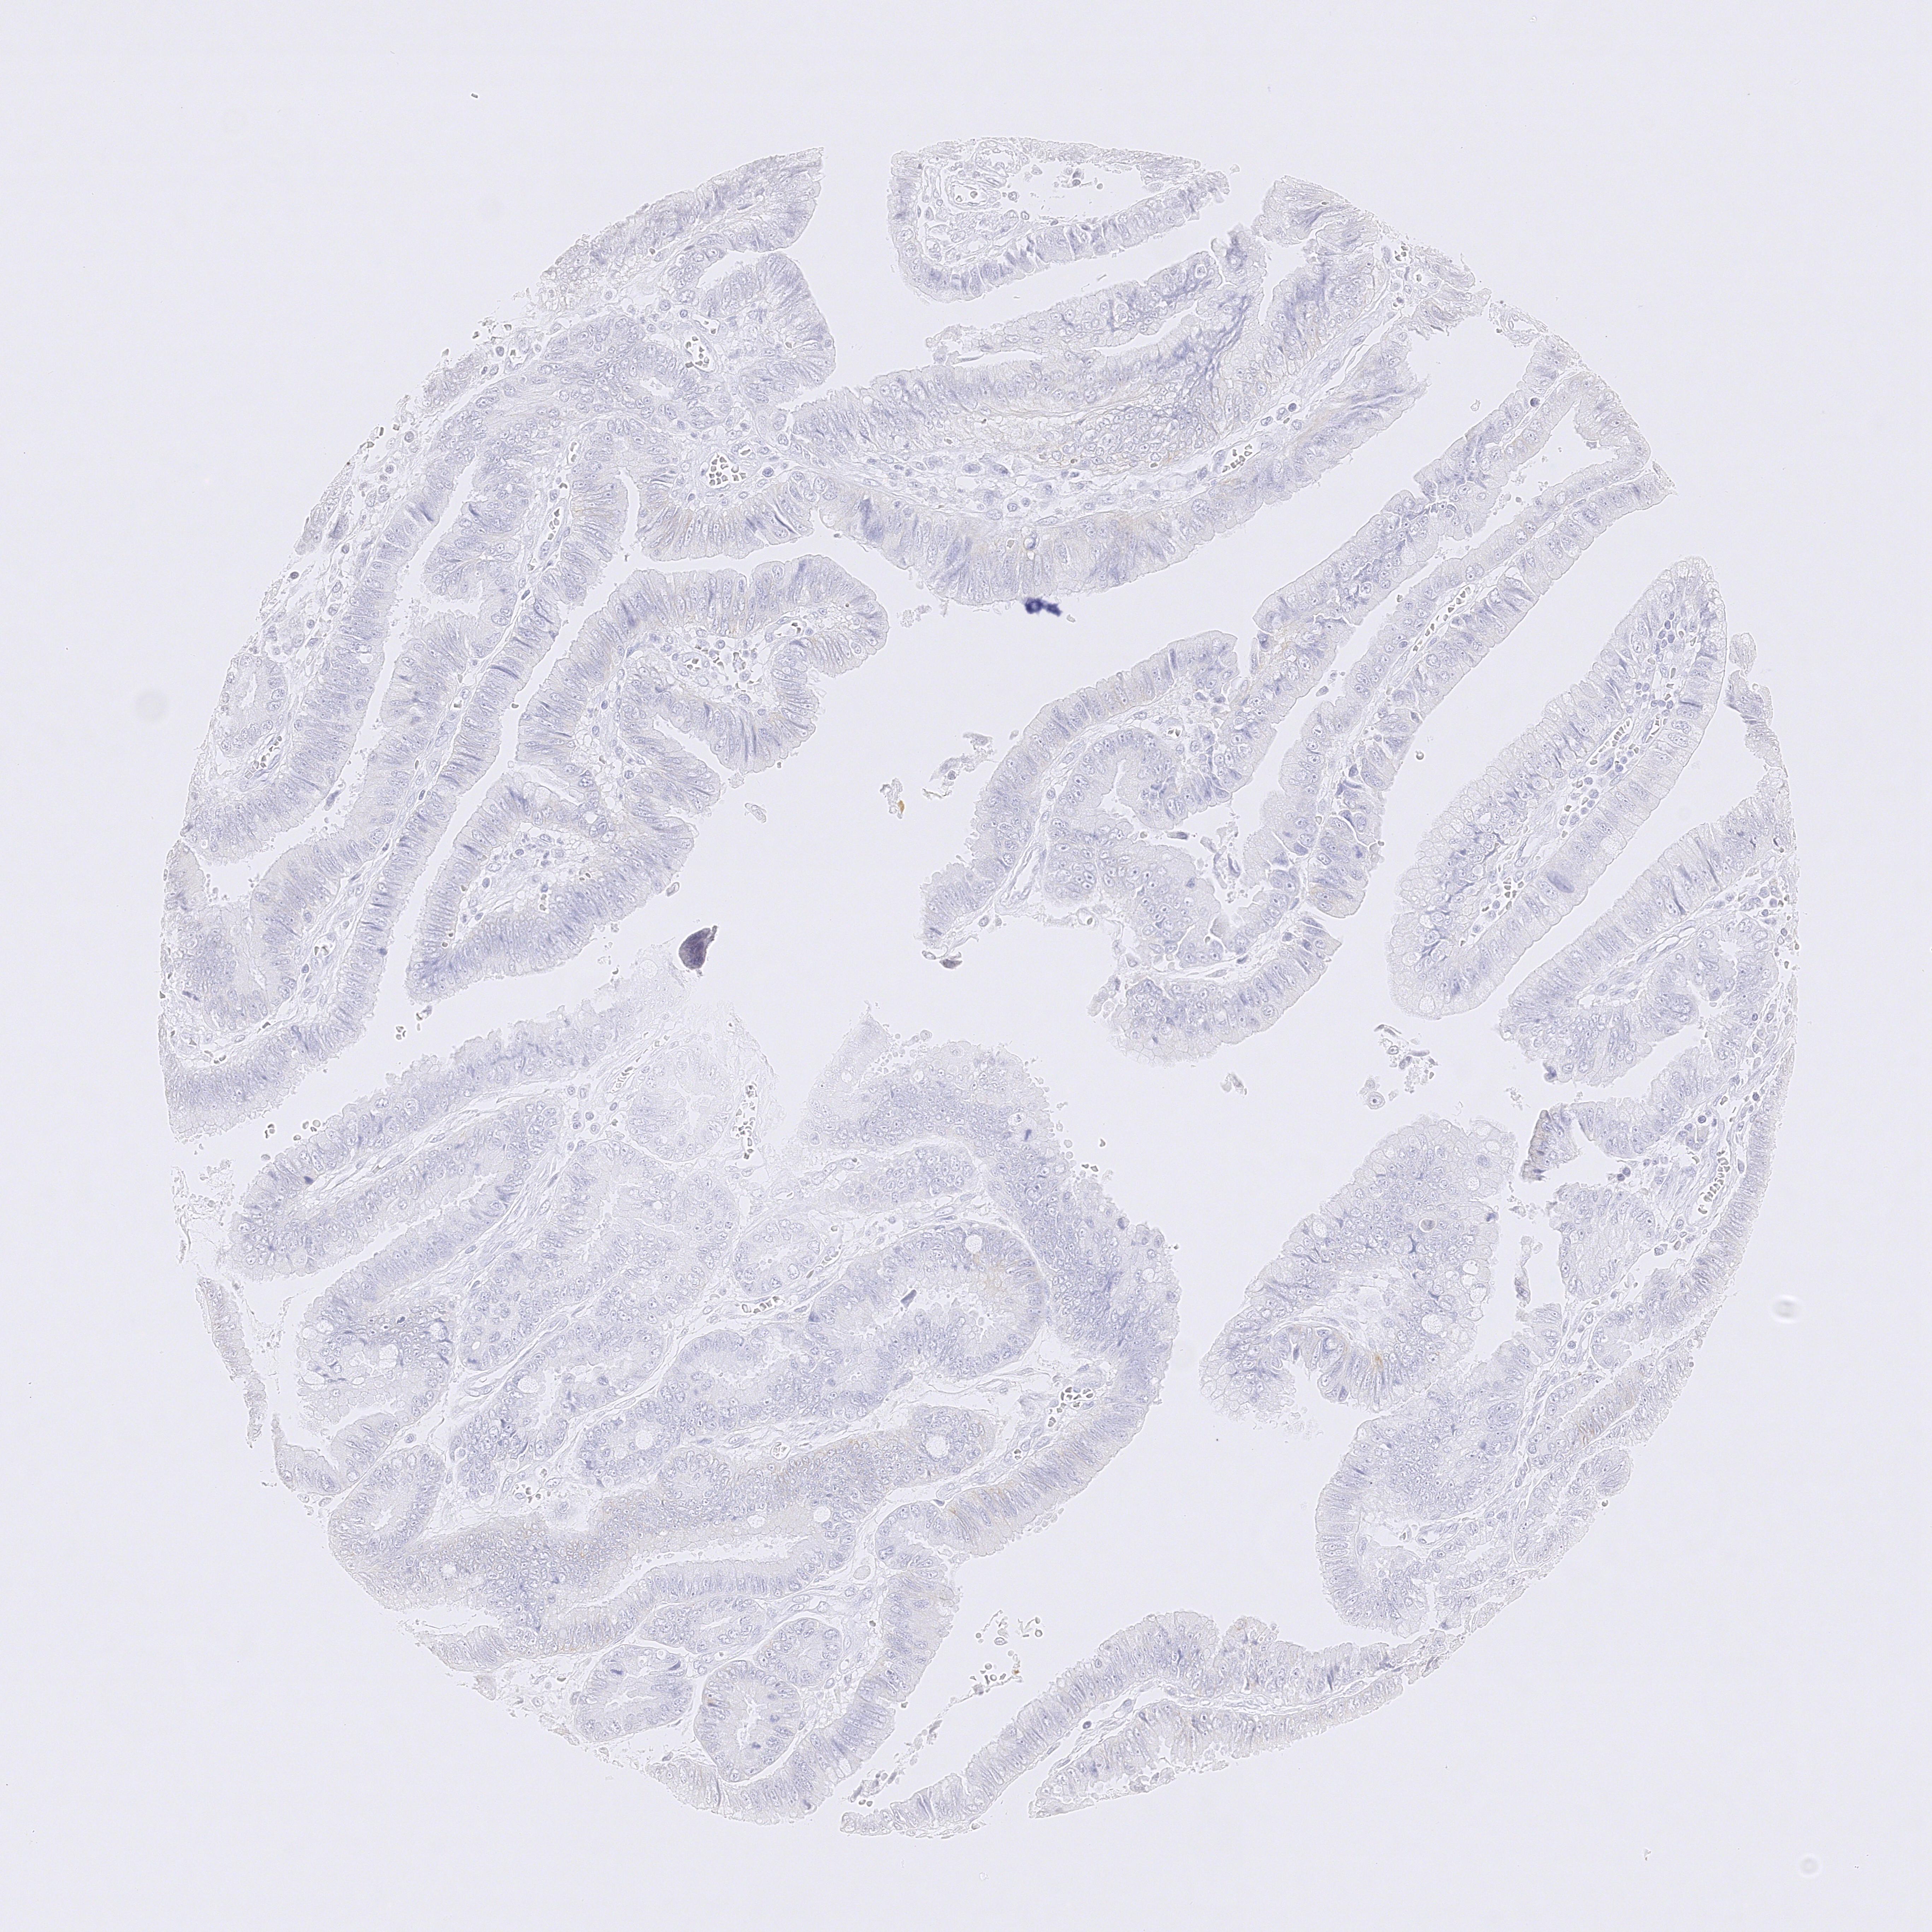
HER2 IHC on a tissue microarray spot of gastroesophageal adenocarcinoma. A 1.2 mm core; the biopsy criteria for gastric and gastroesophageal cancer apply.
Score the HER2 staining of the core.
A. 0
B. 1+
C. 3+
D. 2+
A. 0